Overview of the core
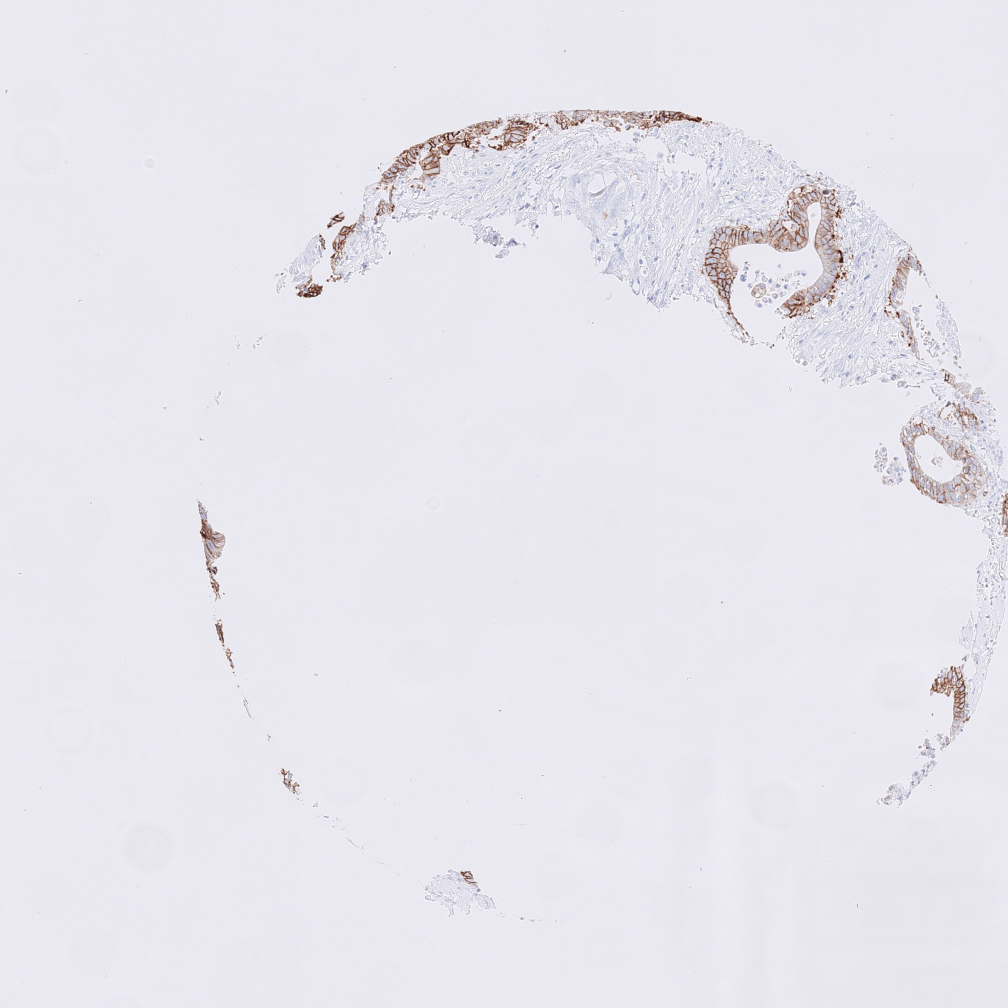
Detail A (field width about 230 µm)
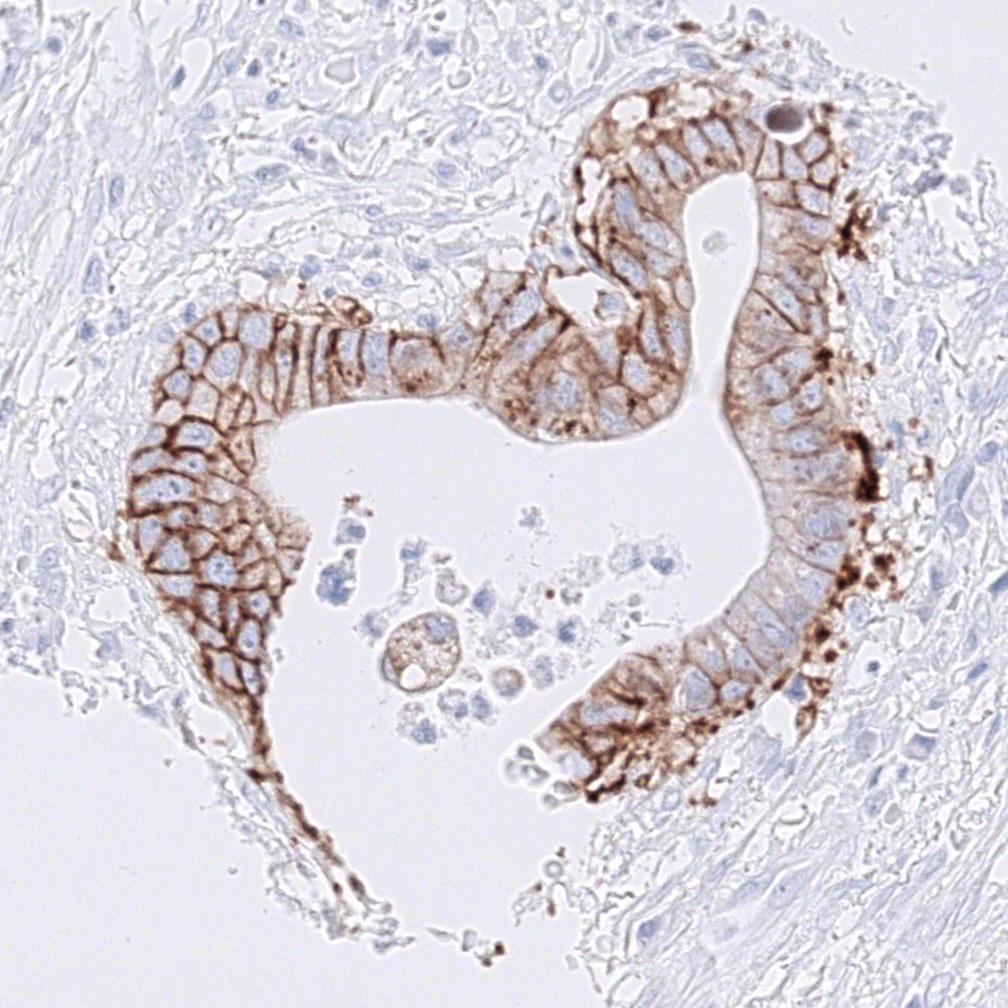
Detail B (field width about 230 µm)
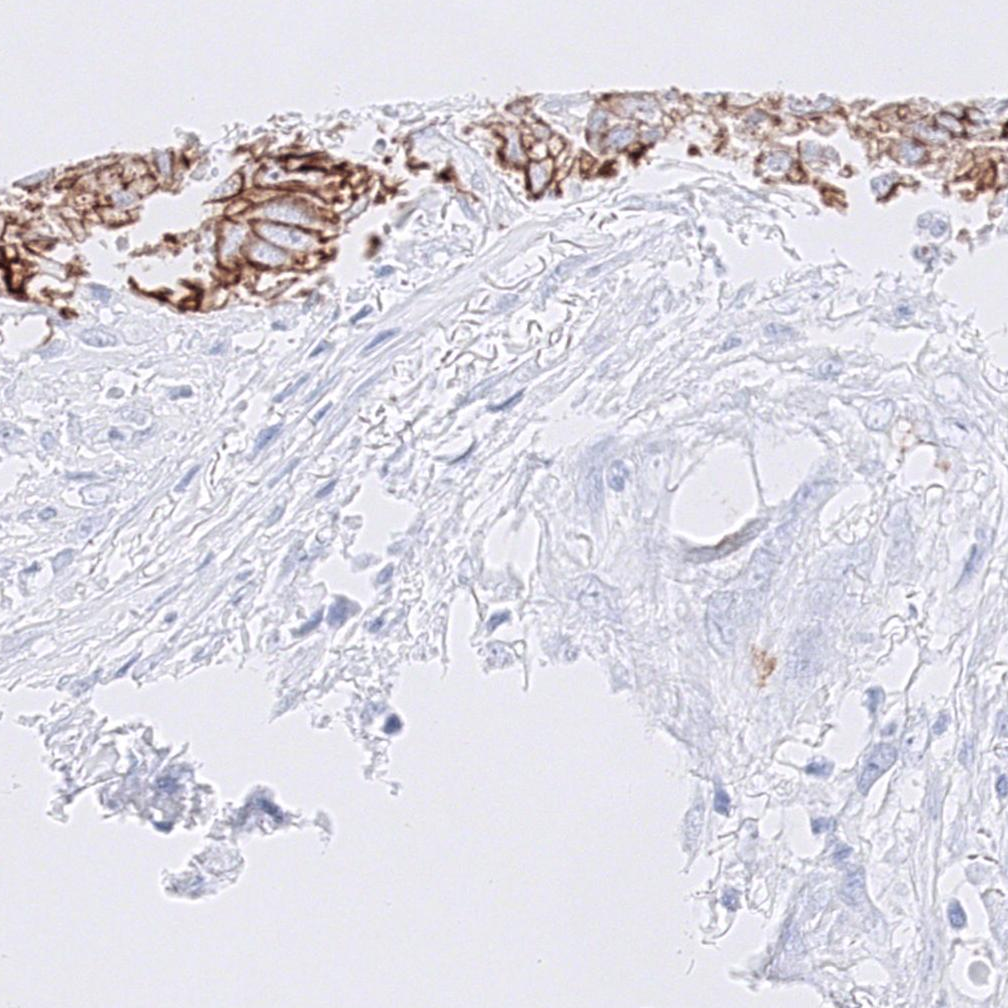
Tissue core of gastroesophageal adenocarcinoma, HER2 immunostain.
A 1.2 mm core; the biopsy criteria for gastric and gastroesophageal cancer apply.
Score 3+, which is positive.